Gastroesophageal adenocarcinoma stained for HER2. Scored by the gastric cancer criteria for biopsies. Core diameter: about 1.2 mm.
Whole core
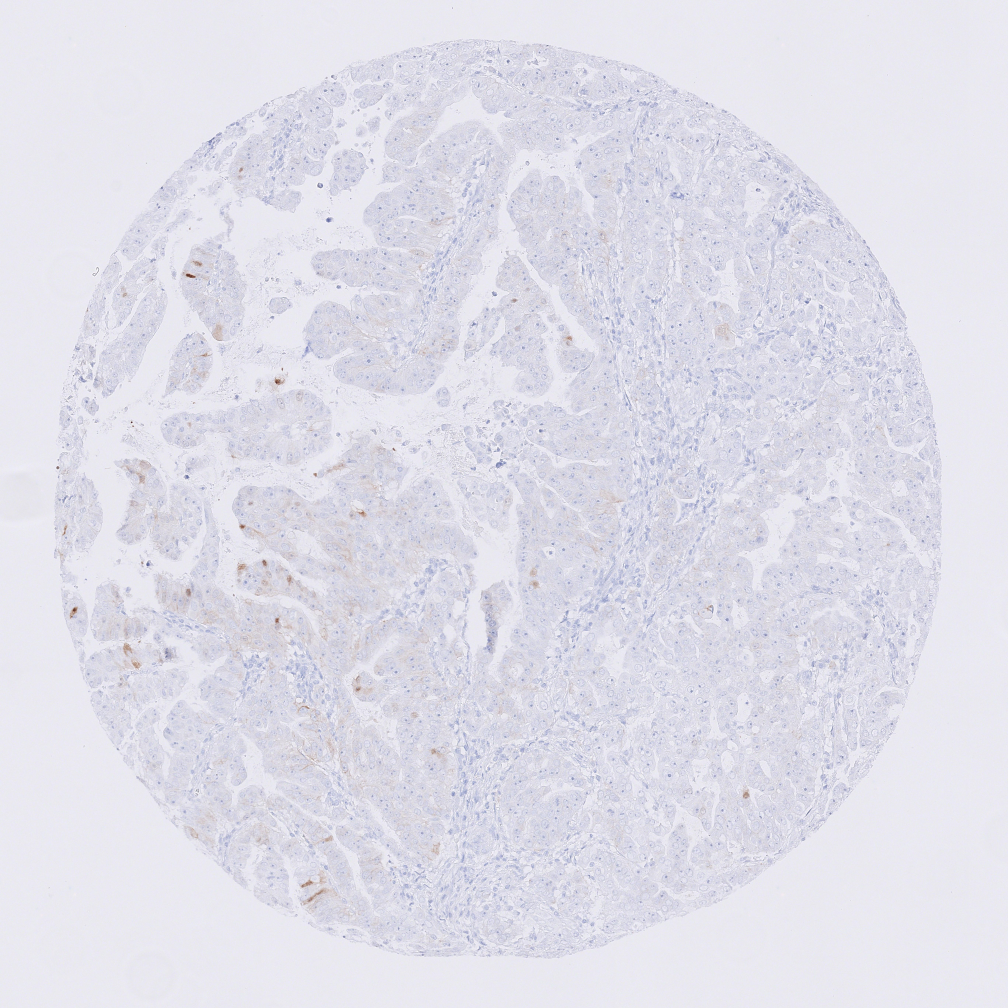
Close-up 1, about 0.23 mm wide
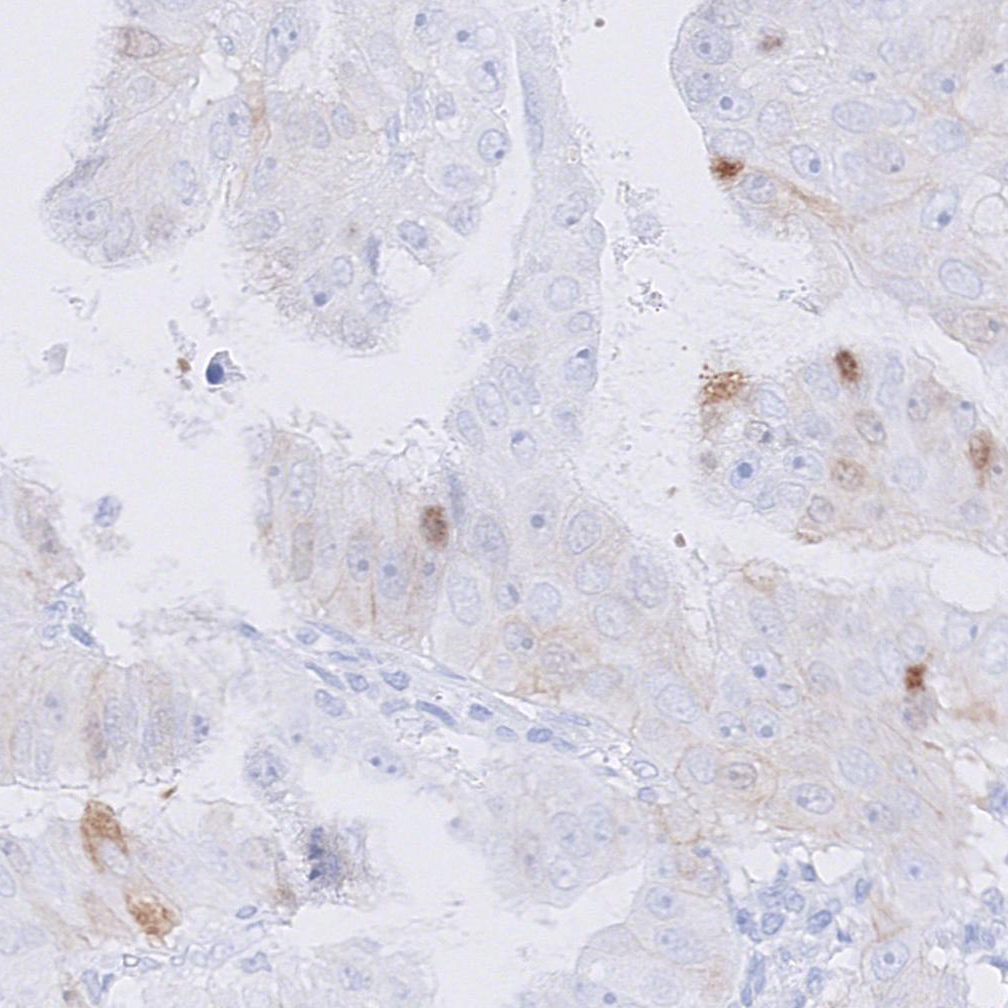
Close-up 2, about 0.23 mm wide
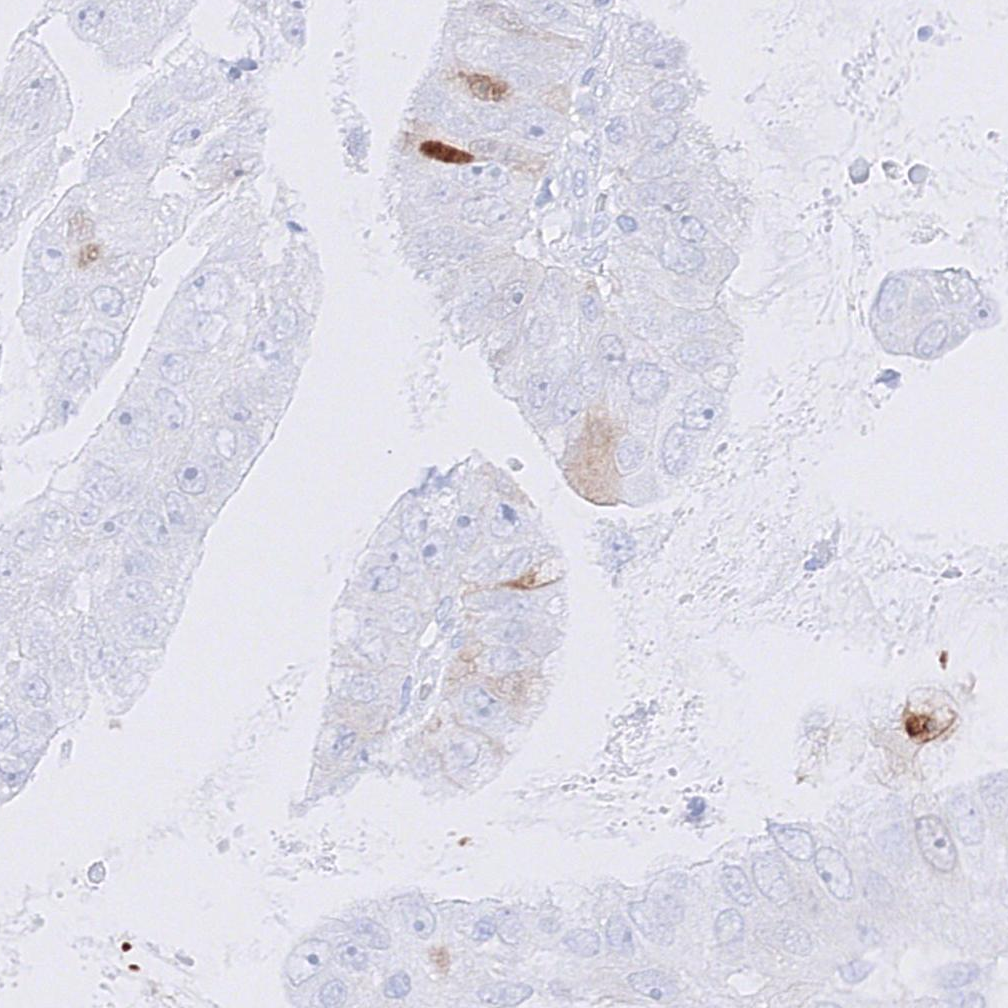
HER2 score: 0
Interpretation: negative